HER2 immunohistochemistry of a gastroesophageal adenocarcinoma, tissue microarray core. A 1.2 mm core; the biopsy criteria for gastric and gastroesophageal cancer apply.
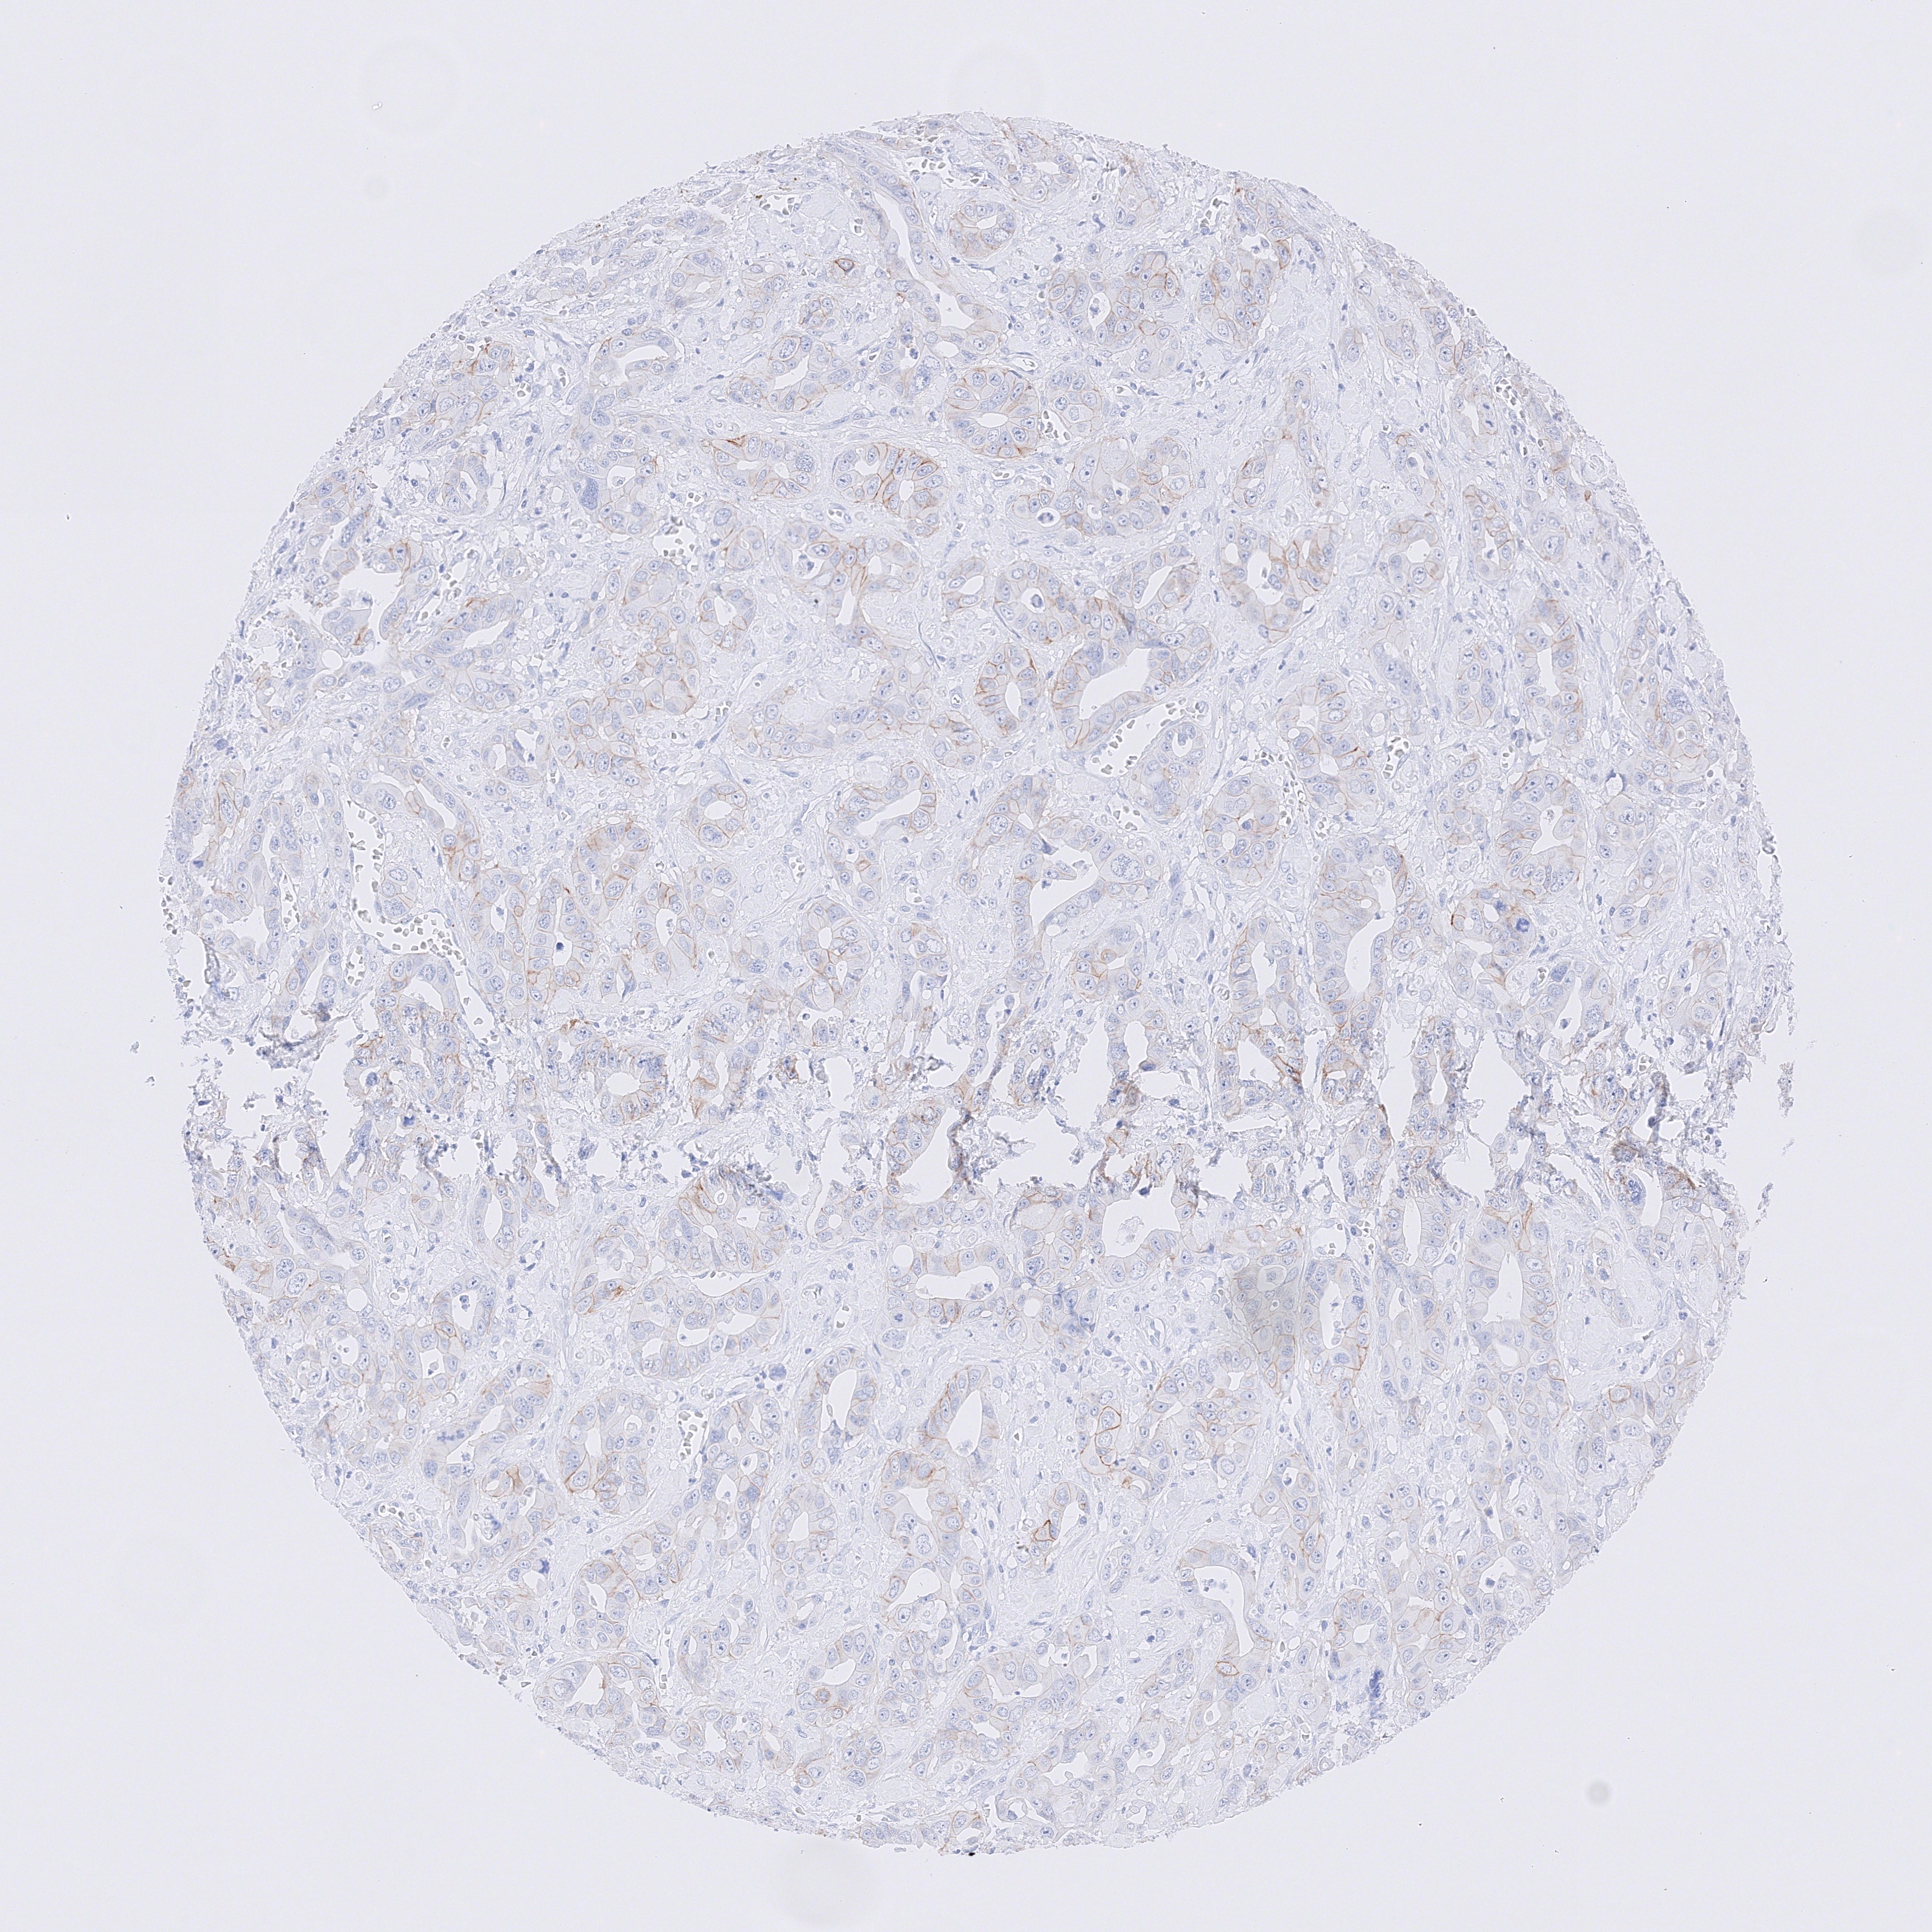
HER2 IHC score 2+, equivocal.
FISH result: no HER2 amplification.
IHC 2+ with this result gives a final HER2 status of negative.